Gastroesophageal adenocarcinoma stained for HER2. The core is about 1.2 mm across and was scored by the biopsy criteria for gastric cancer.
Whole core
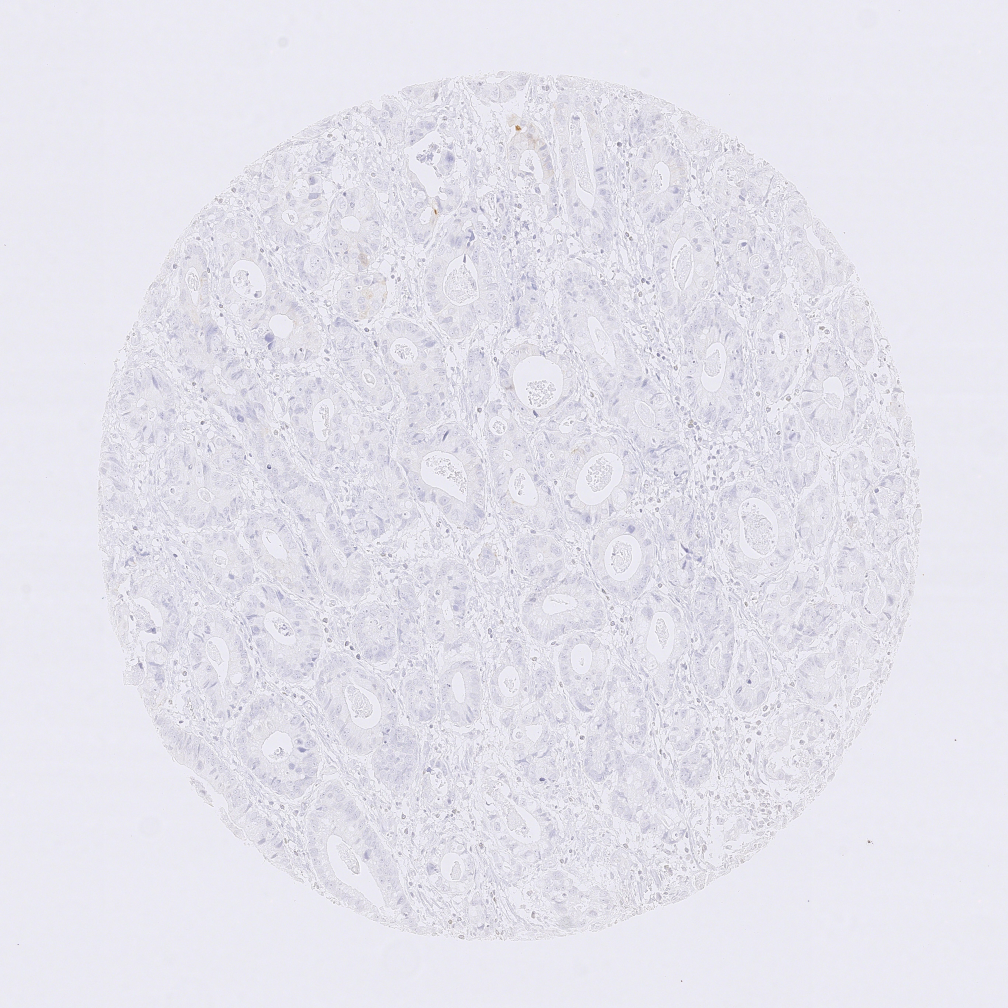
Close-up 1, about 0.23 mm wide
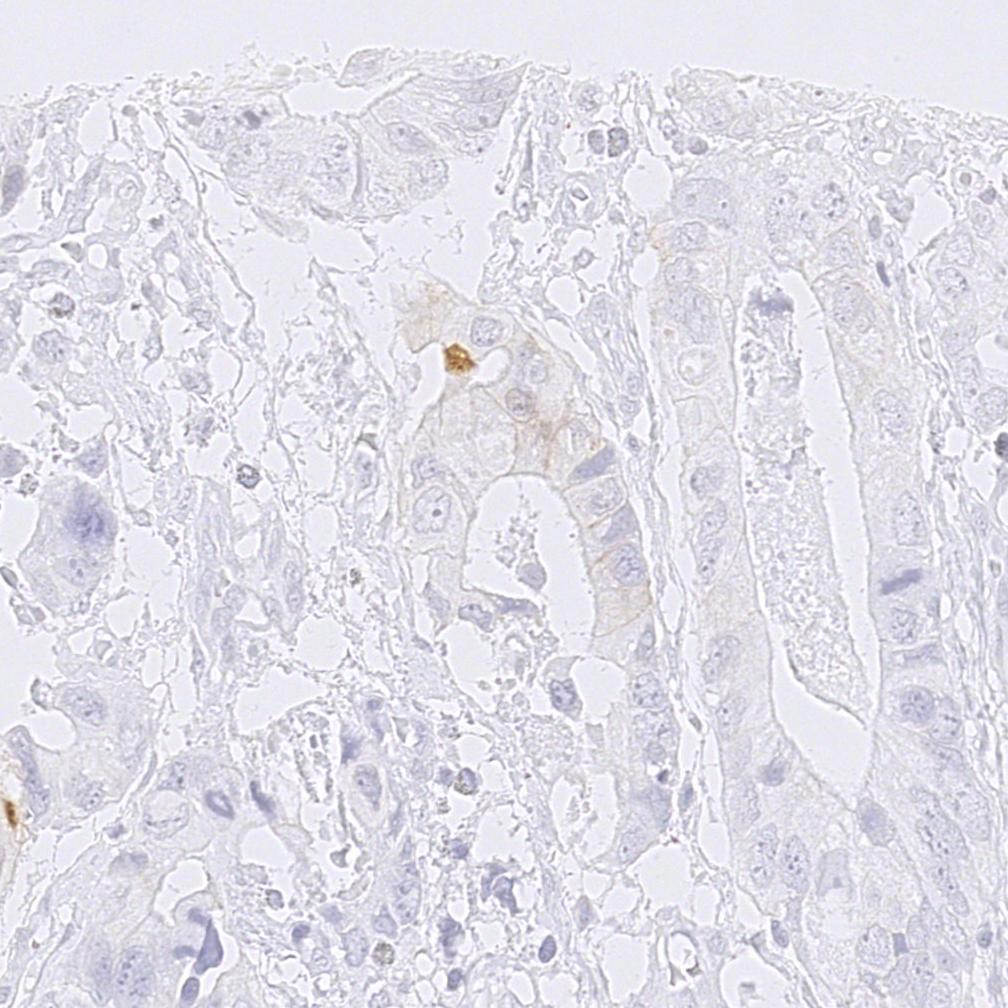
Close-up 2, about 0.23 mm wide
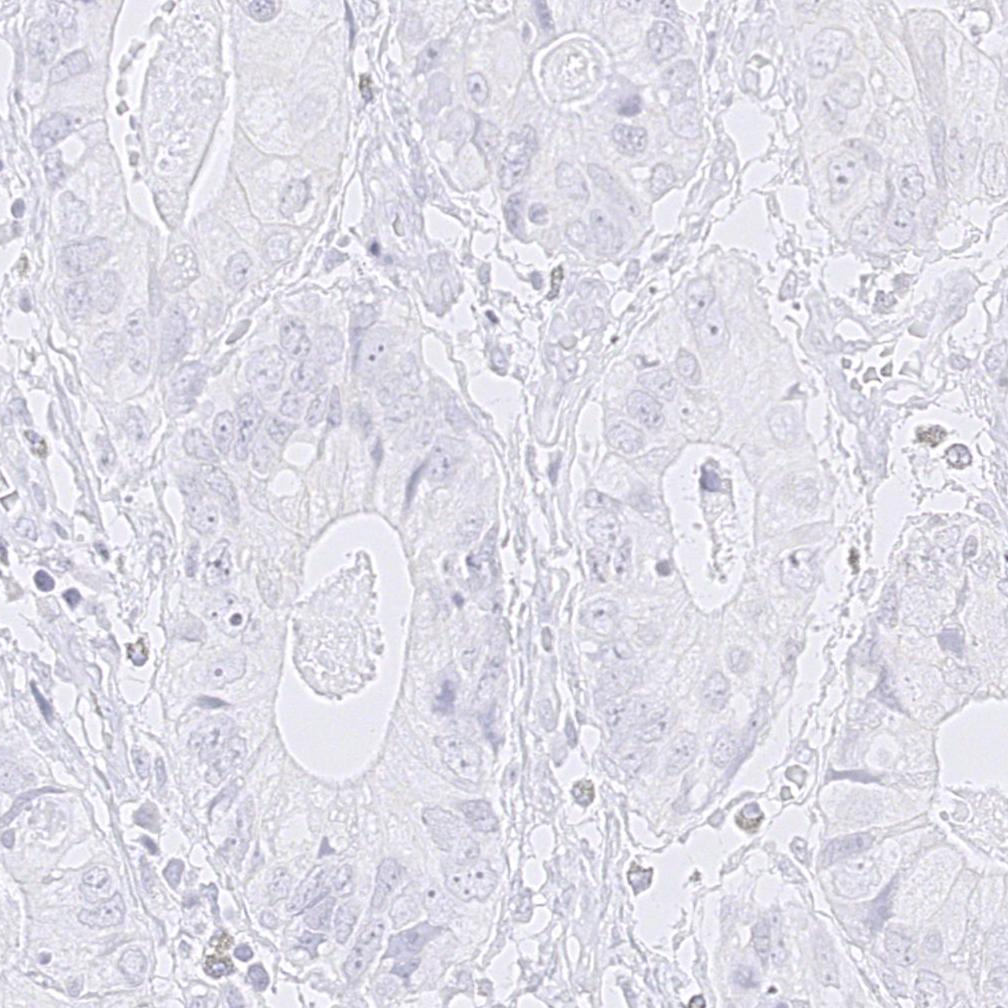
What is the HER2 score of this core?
Score 0, which is negative.